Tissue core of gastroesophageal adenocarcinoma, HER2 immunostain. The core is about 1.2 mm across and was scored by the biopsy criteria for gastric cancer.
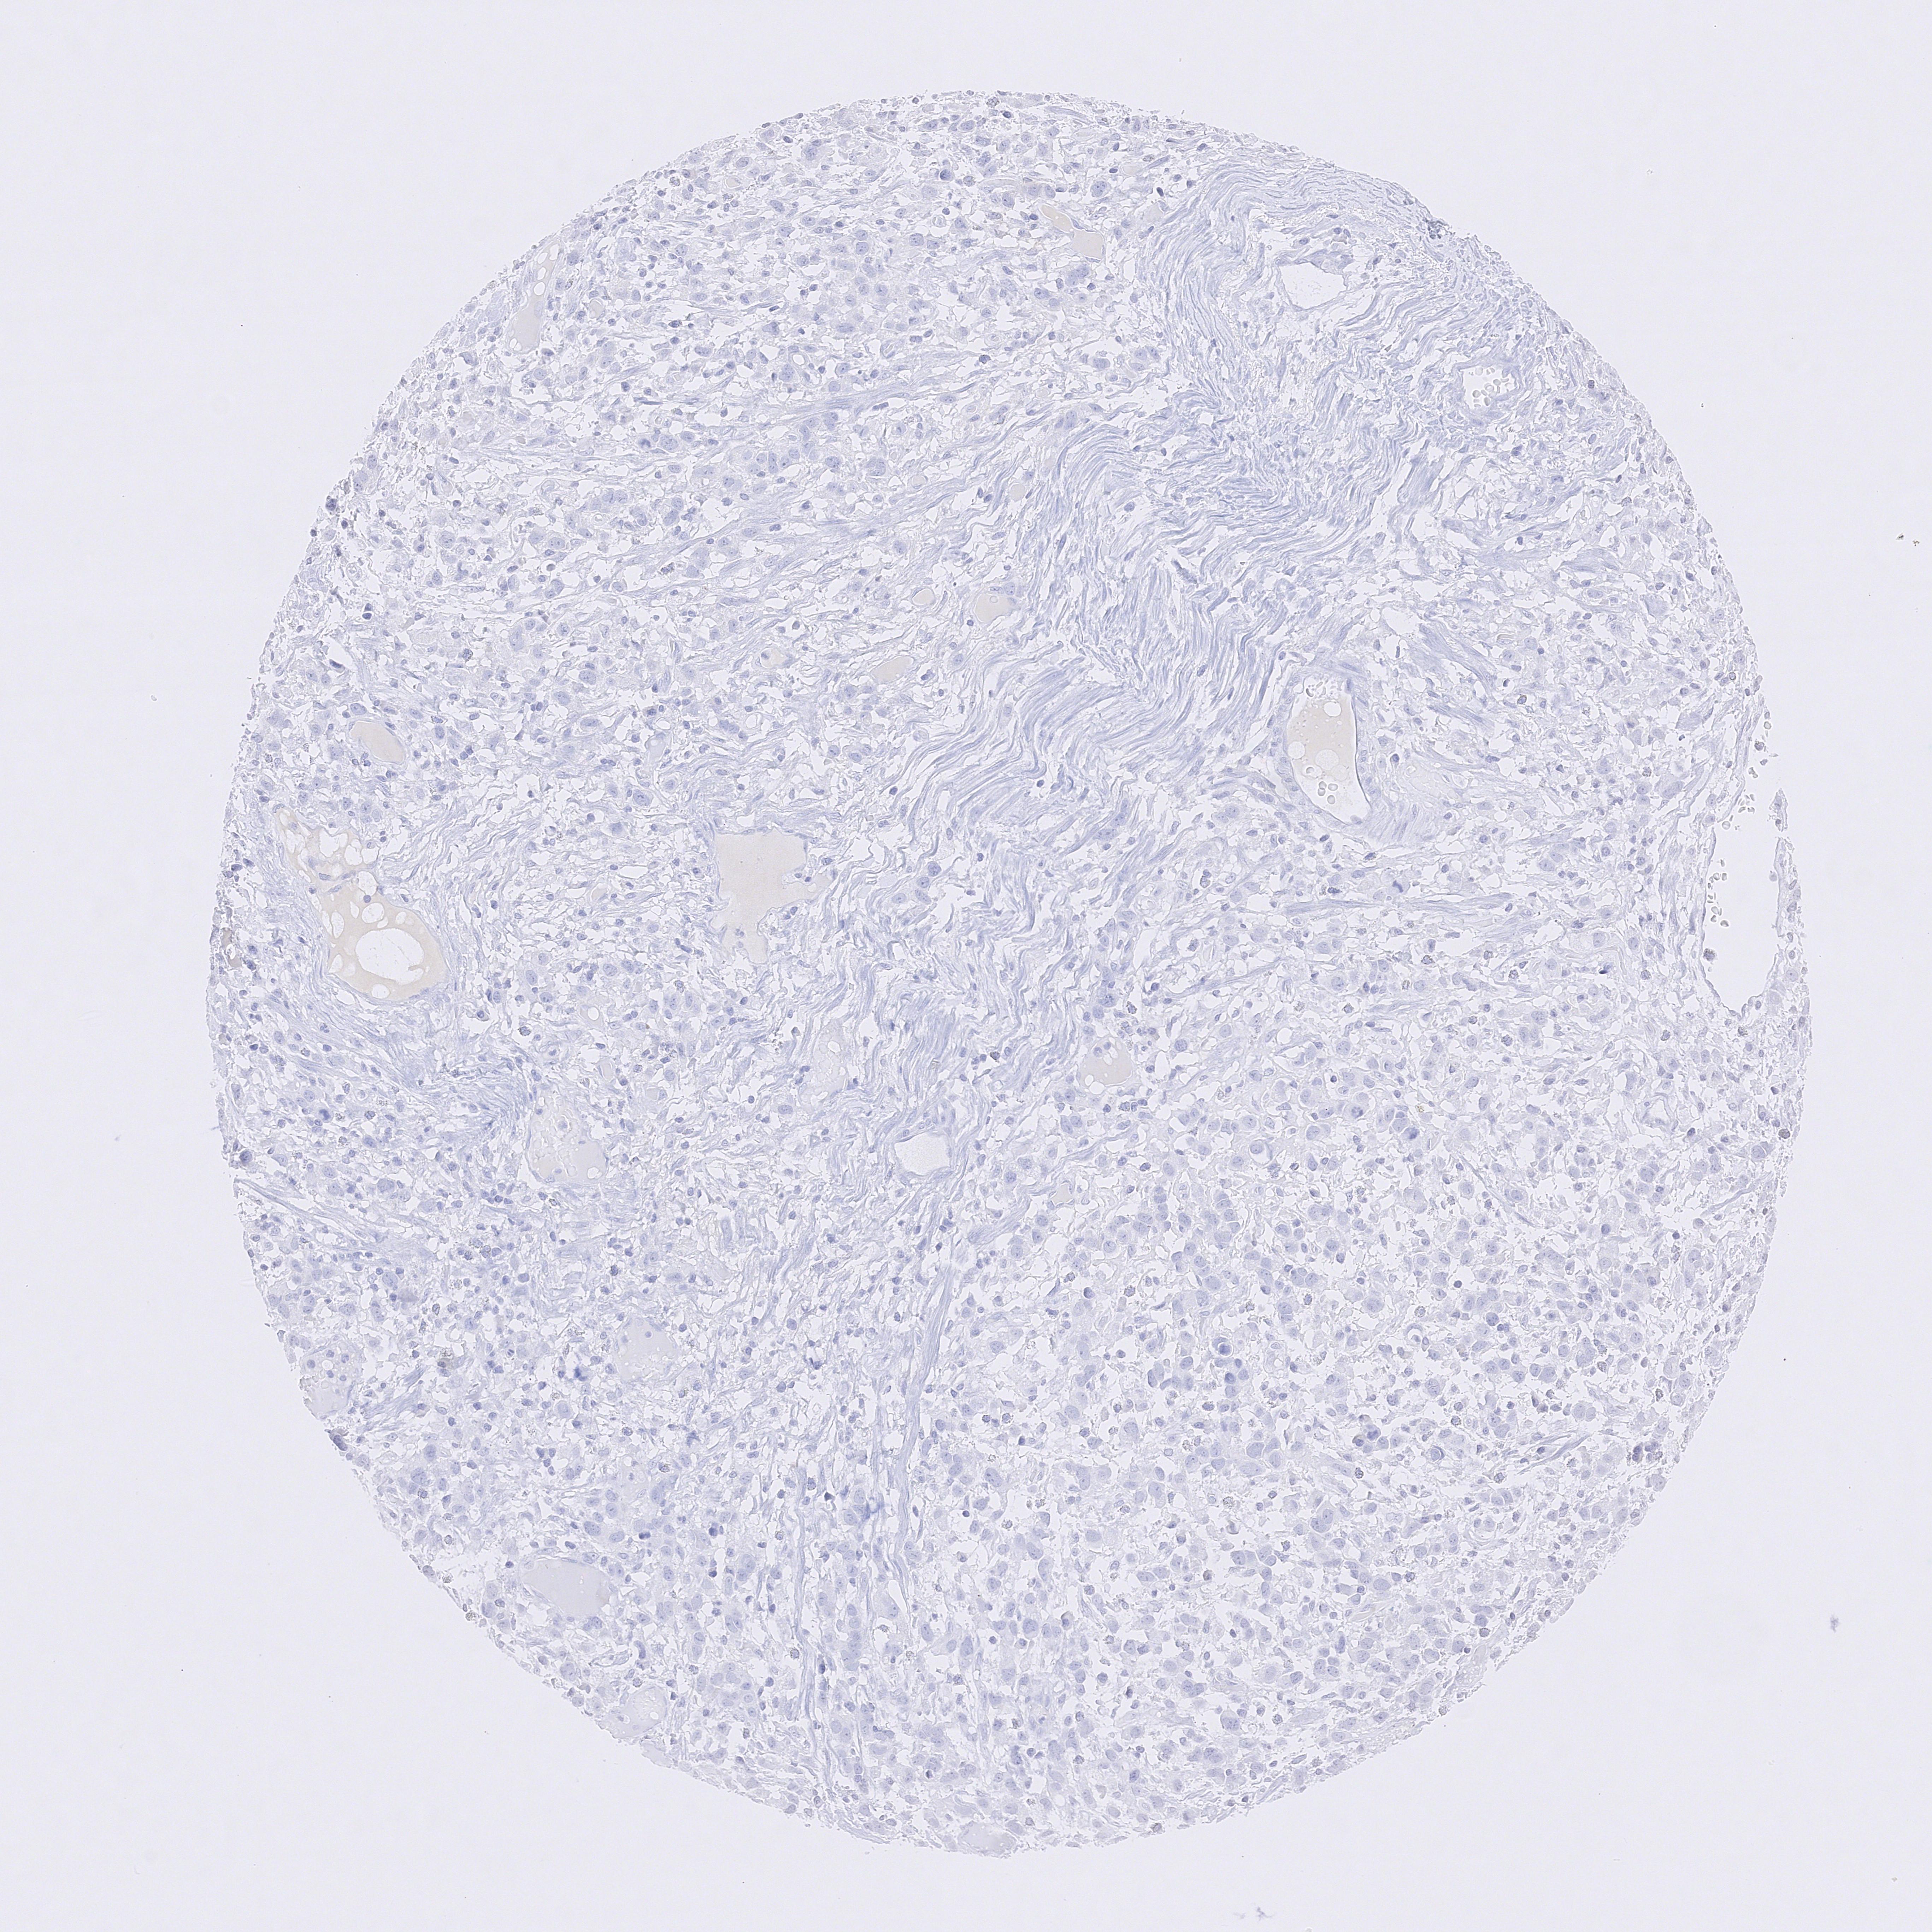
Score 0, which is negative.